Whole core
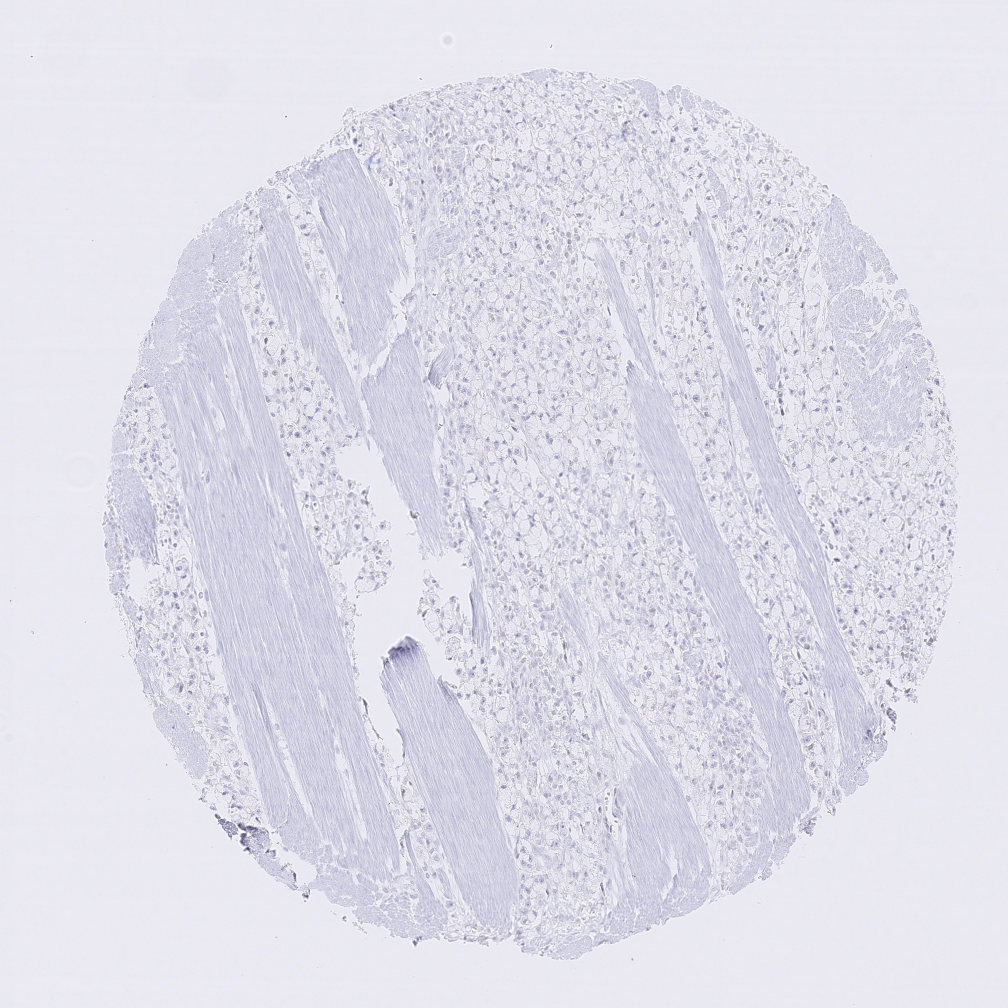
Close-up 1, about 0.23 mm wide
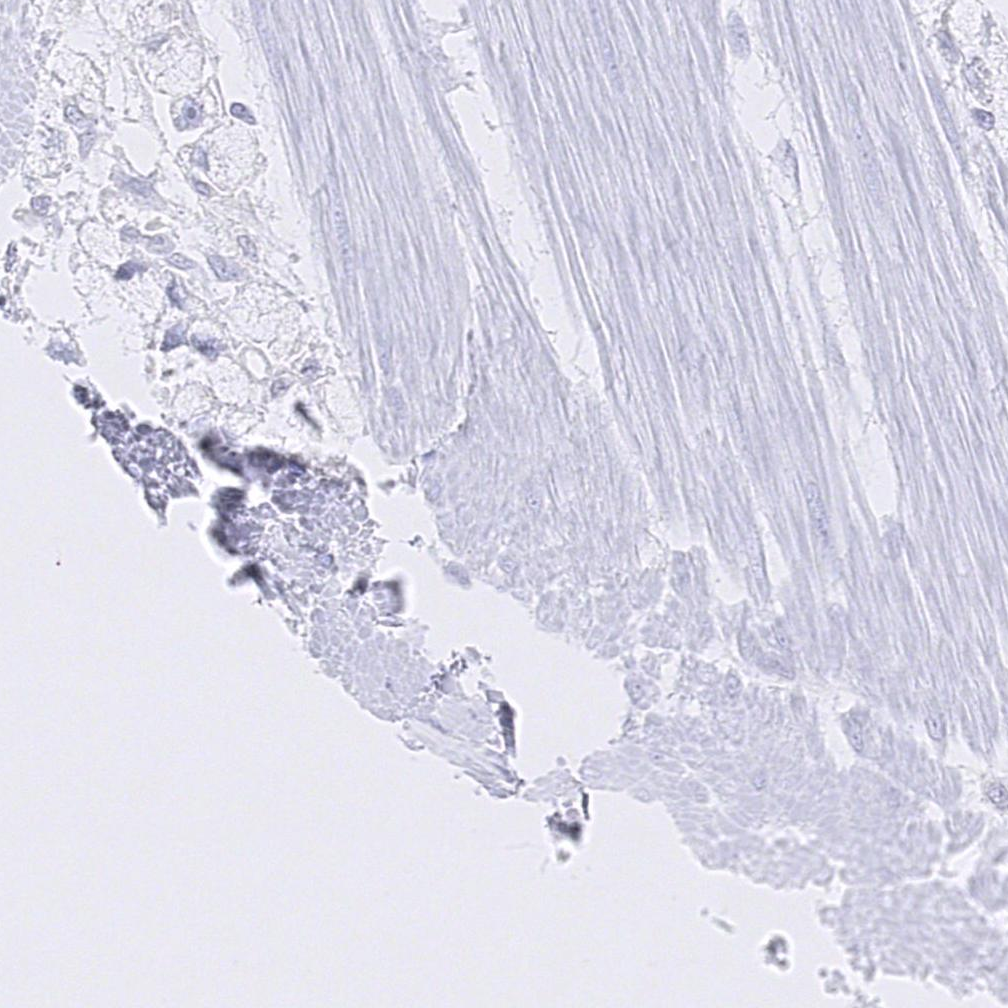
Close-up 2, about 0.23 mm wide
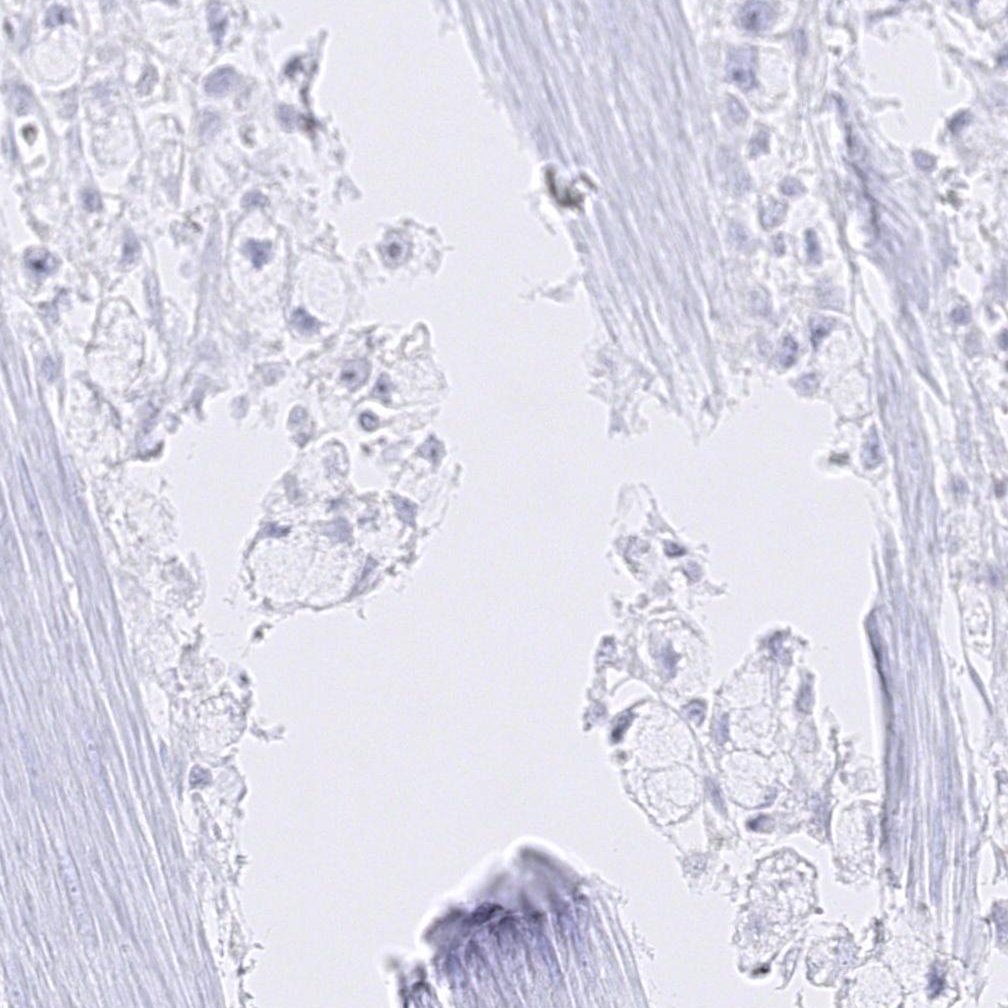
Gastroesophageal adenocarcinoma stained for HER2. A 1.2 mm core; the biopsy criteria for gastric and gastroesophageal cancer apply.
{"her2_score": "0", "interpretation": "negative"}